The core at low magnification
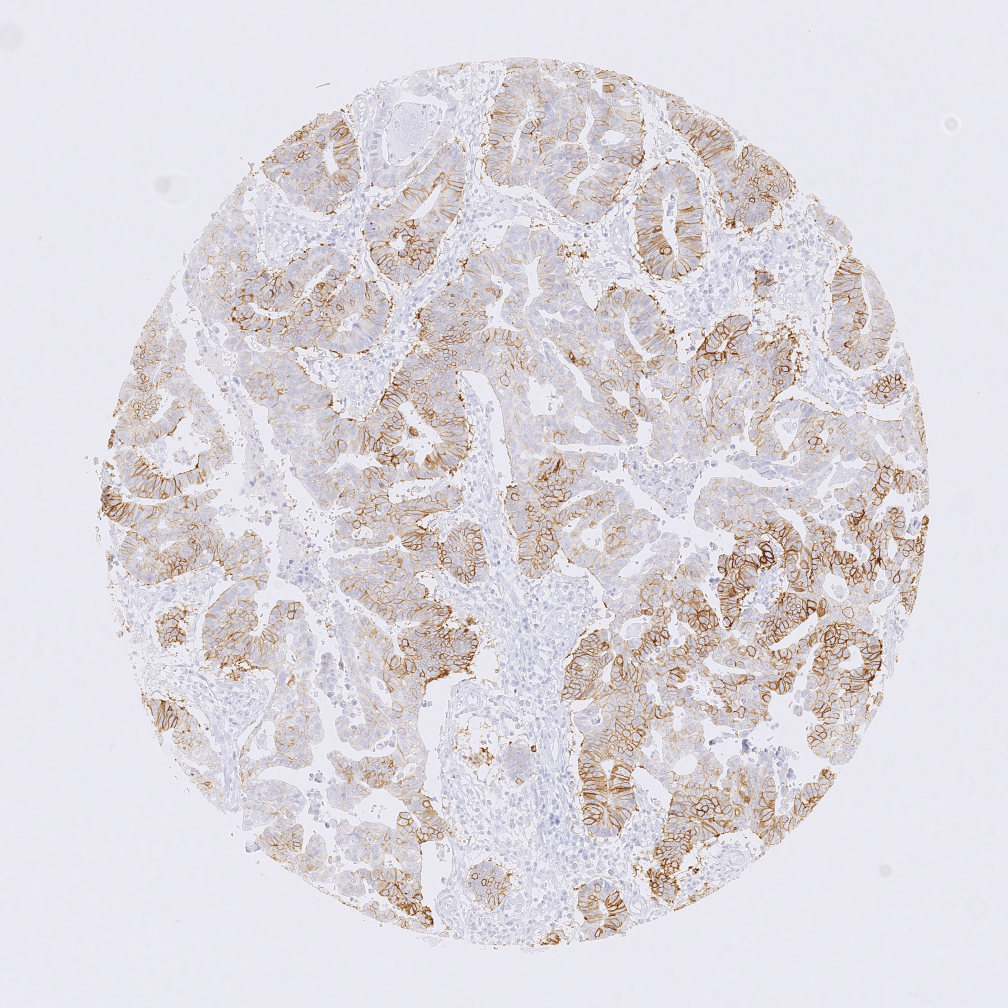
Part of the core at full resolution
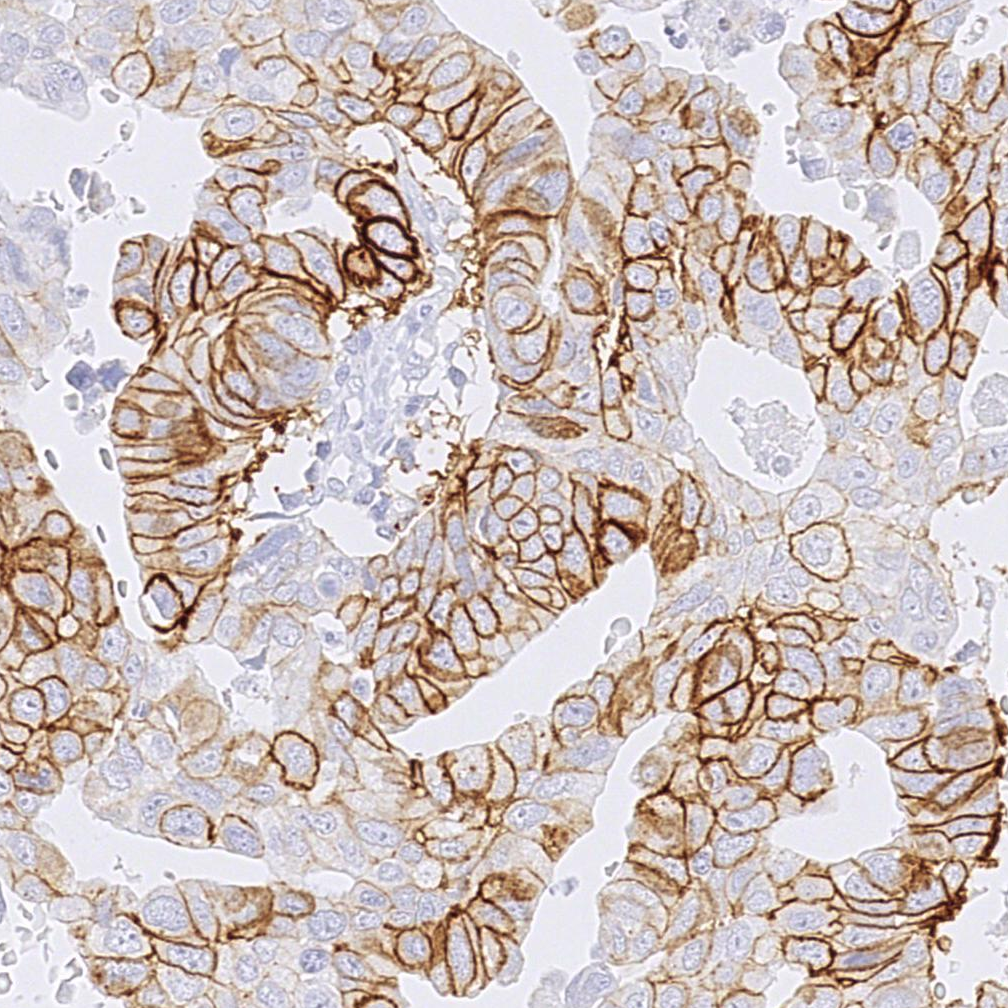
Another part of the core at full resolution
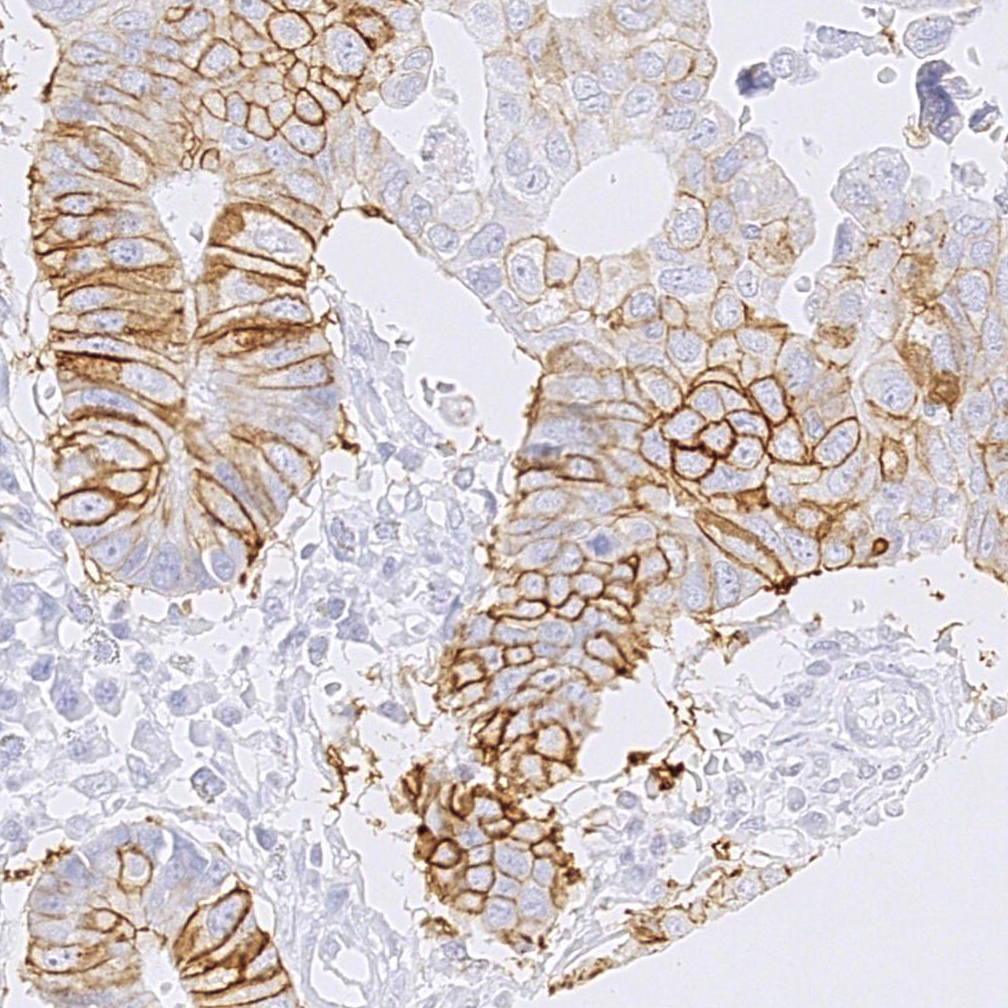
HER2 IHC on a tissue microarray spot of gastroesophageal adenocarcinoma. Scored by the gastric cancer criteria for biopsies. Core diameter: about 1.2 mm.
HER2 IHC score: 3+
Interpretation: positive